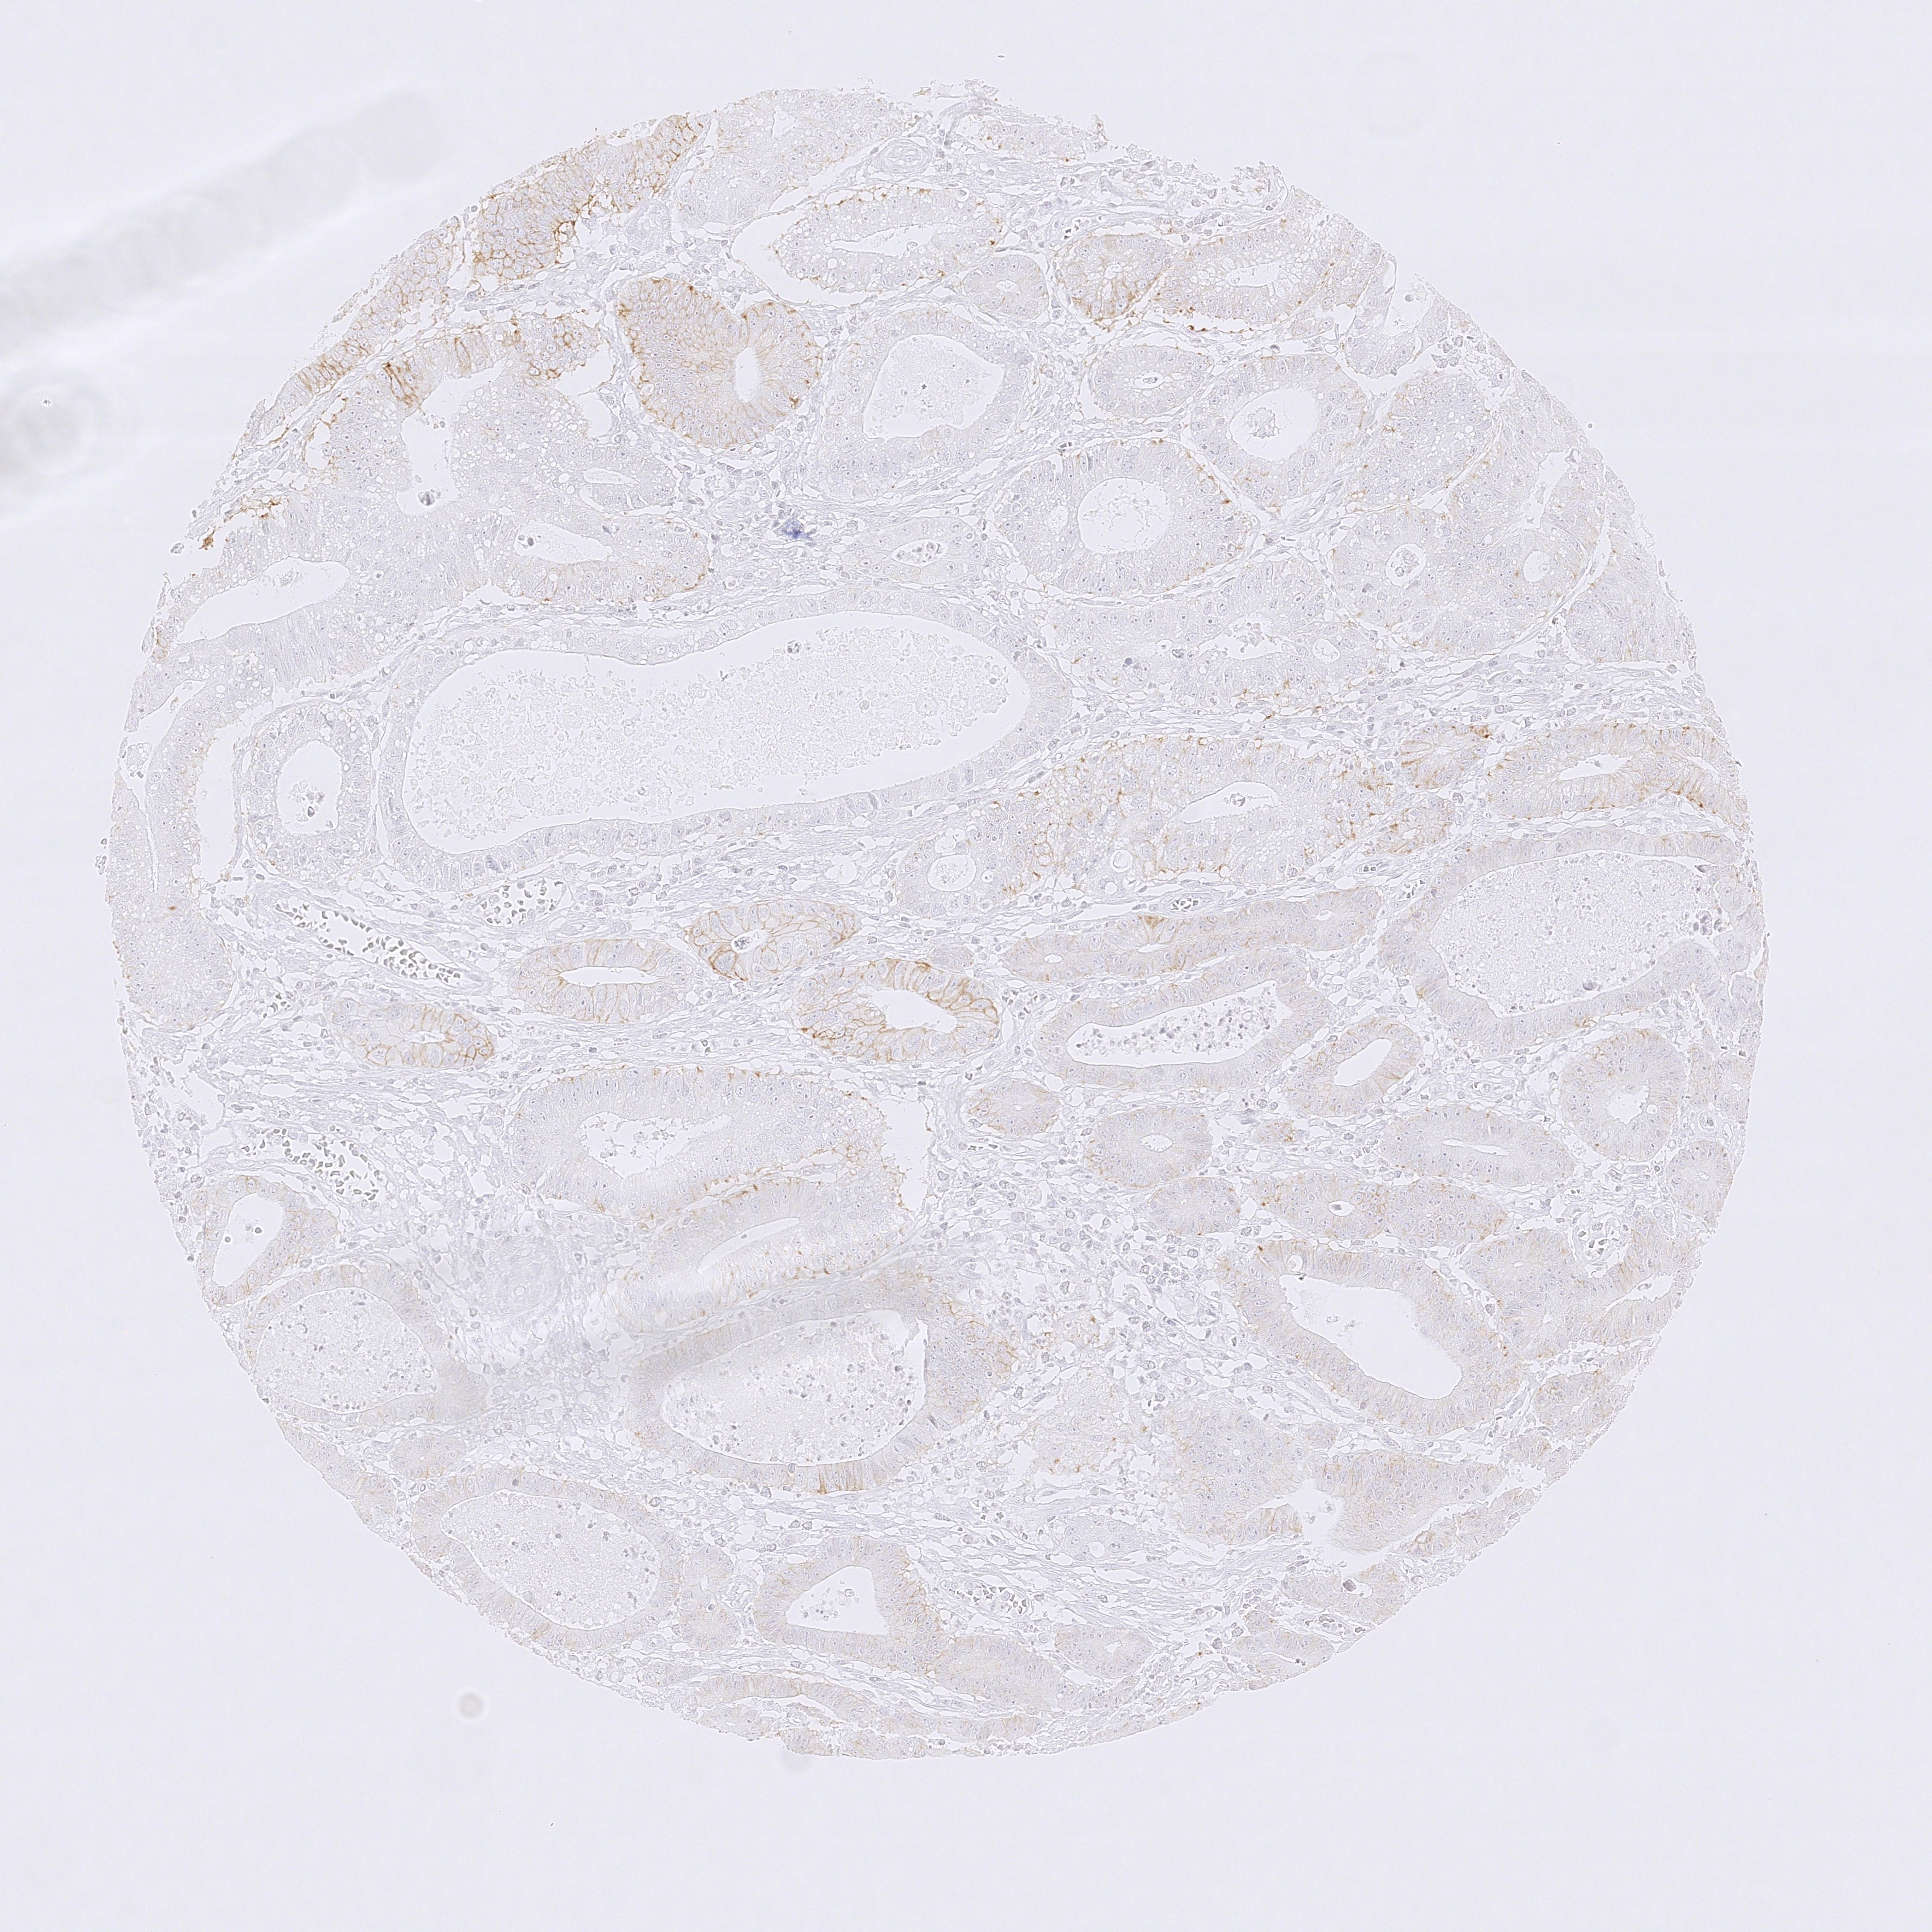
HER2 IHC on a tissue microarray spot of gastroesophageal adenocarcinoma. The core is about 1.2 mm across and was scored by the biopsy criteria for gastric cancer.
IHC score 2+, equivocal.
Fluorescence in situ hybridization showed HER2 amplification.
The final HER2 status is positive.